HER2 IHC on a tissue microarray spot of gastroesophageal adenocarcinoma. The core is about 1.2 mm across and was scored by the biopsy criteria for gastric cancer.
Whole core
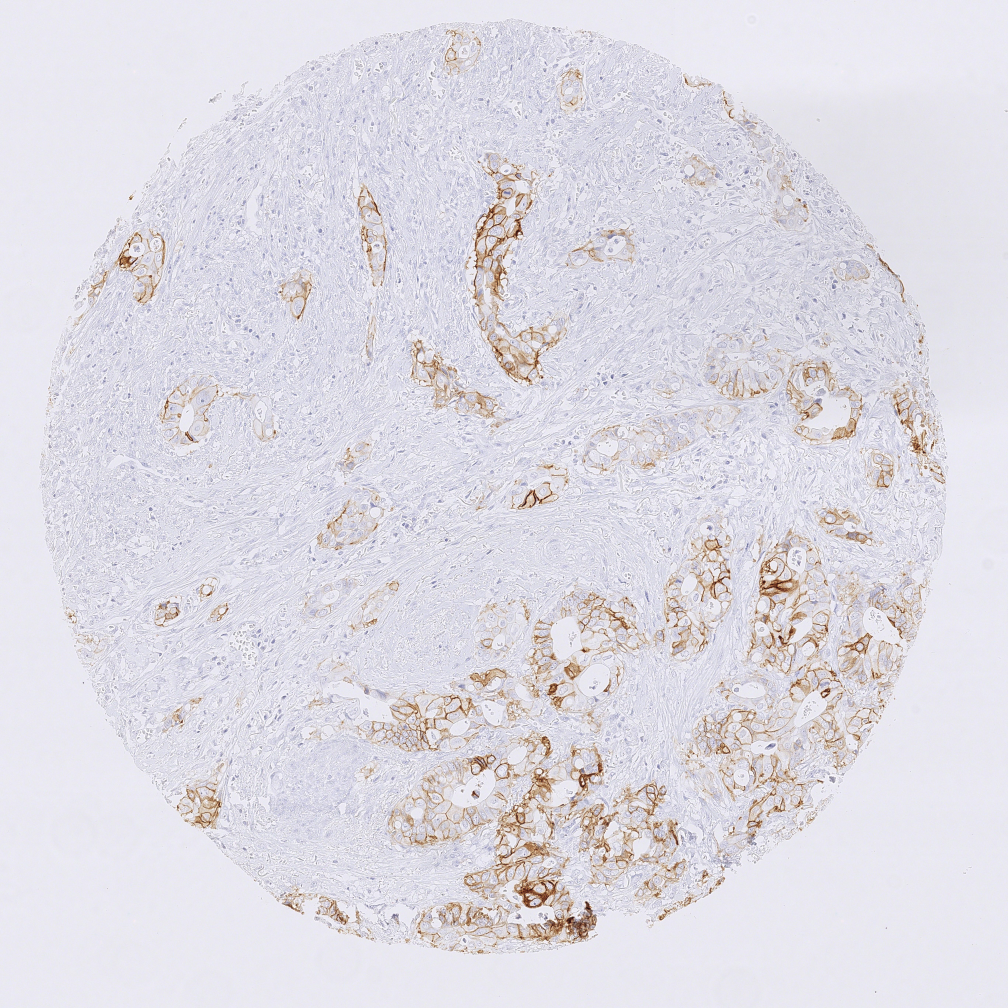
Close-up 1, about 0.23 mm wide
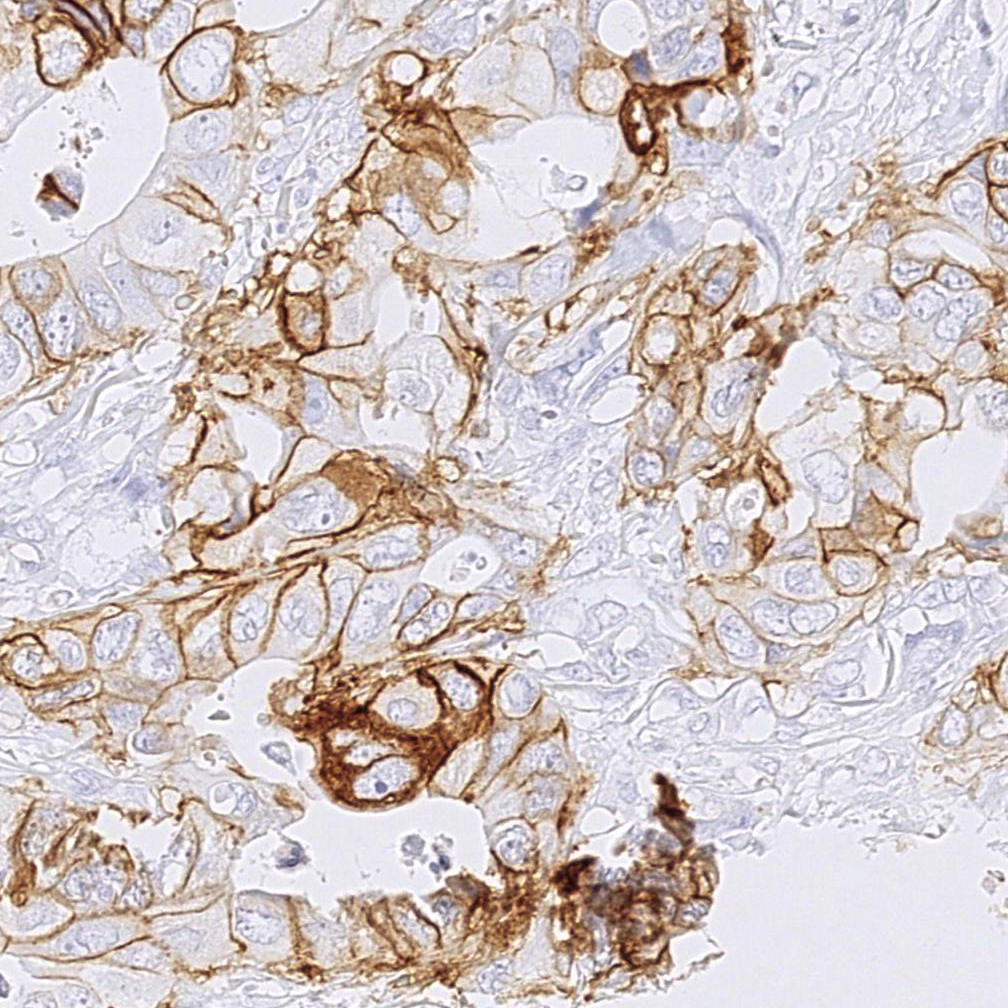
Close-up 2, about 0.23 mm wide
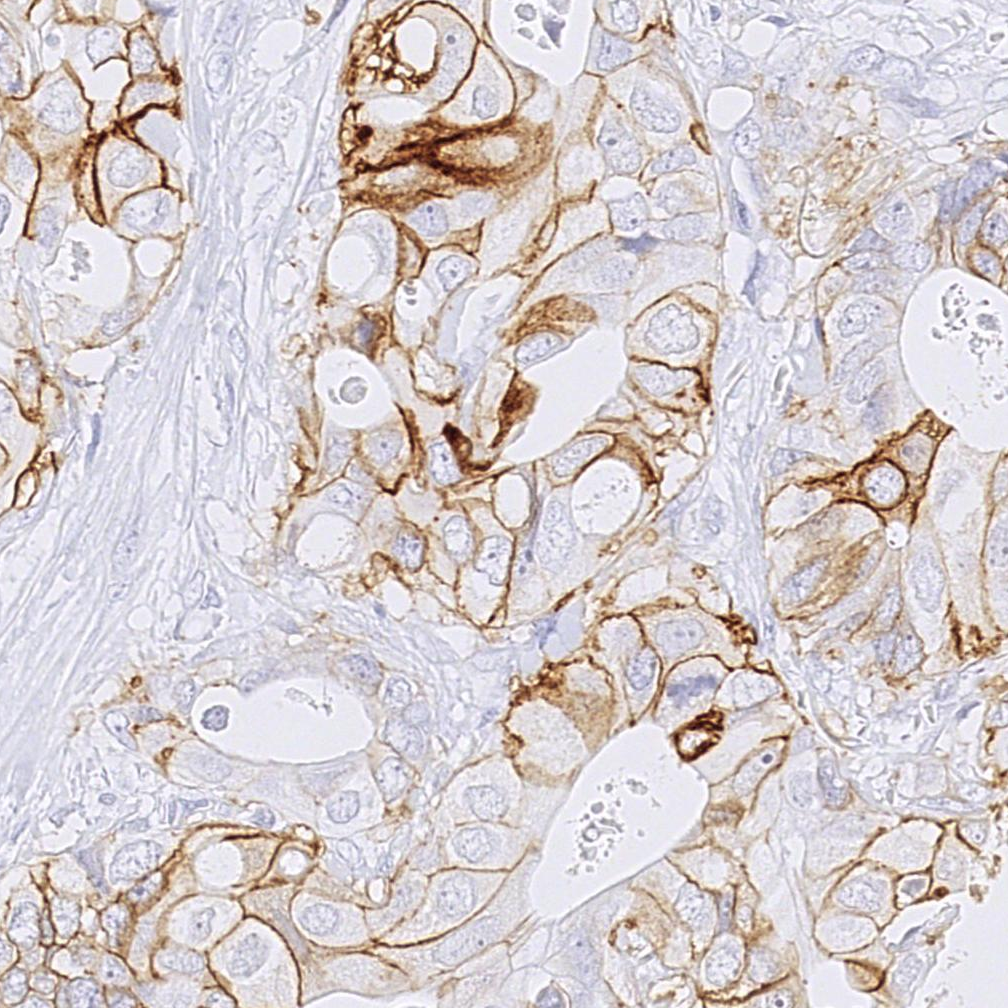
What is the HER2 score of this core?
IHC score 2+, equivocal.
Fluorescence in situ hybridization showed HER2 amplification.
Final HER2 status: positive.